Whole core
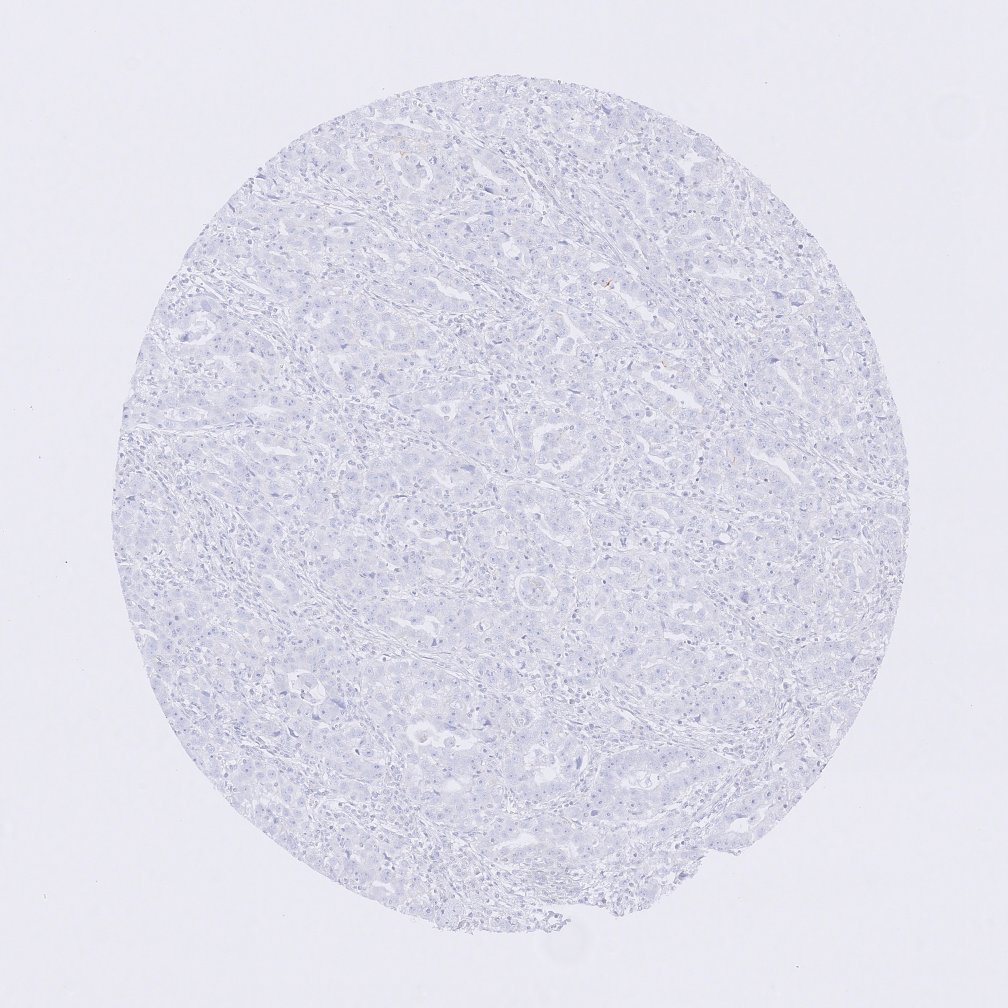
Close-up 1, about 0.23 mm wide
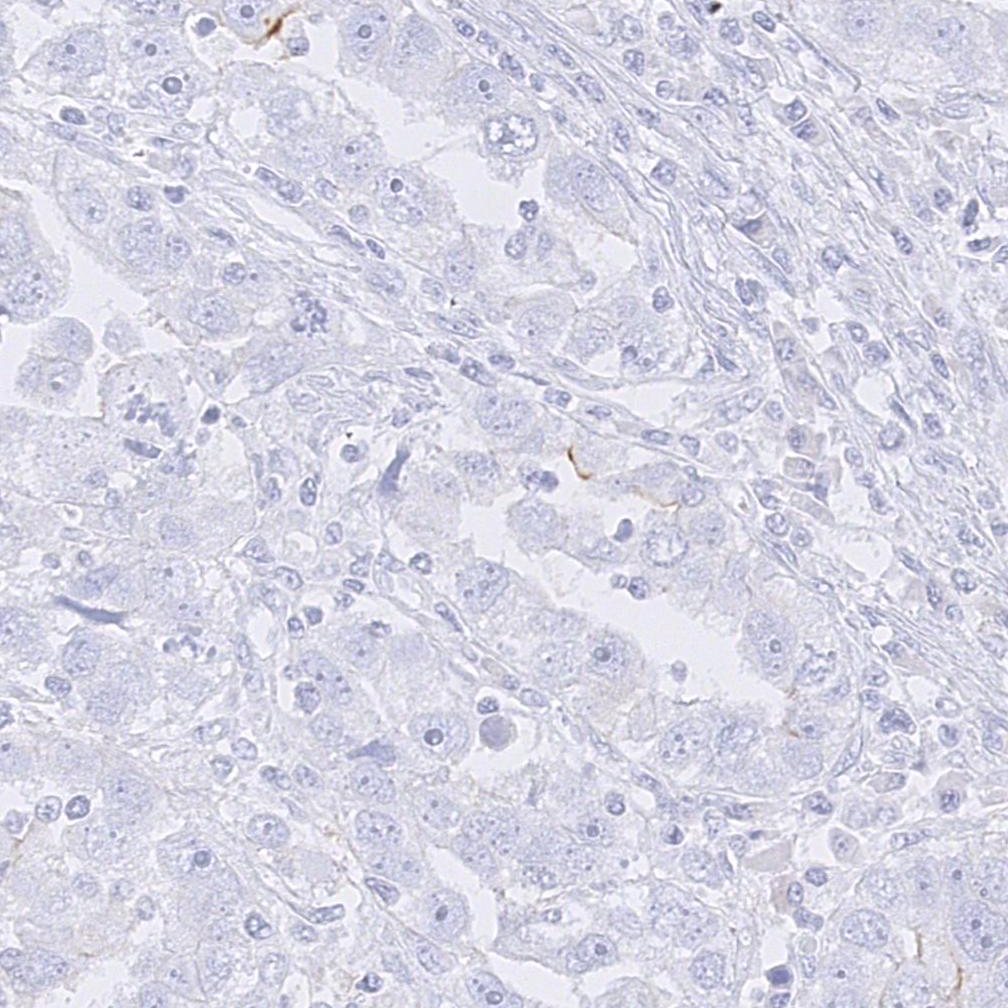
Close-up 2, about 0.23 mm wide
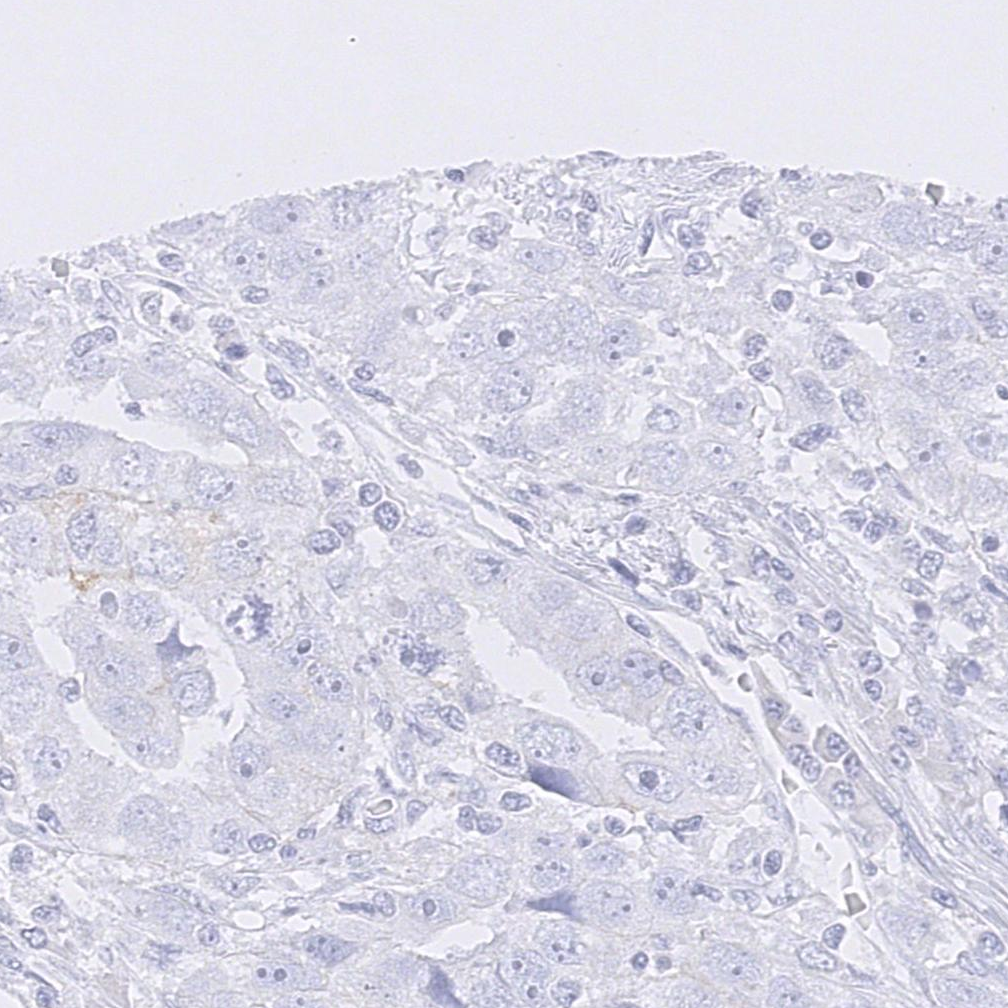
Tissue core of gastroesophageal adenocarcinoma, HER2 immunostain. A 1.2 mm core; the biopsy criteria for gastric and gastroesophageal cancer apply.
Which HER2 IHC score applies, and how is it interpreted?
HER2 IHC score 0, defined as no membrane staining, or staining in fewer than 5 tumor cells. The result is negative.